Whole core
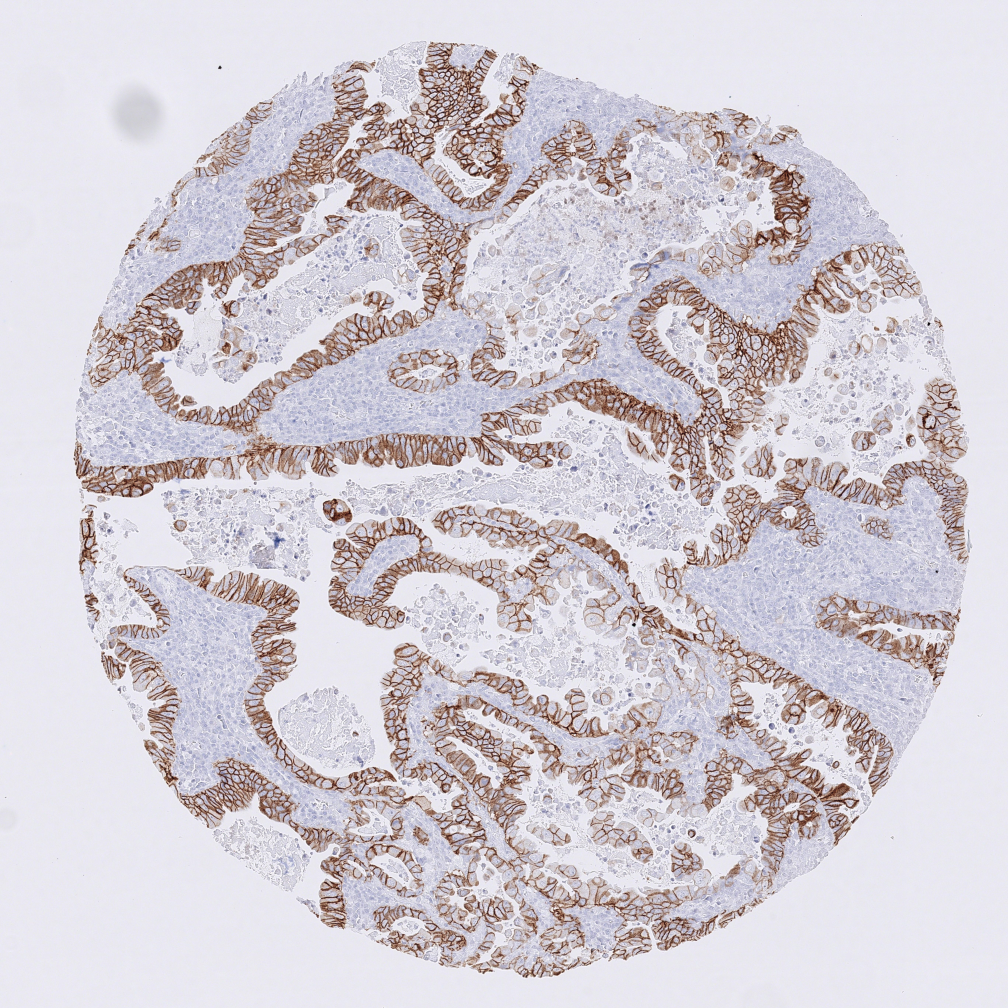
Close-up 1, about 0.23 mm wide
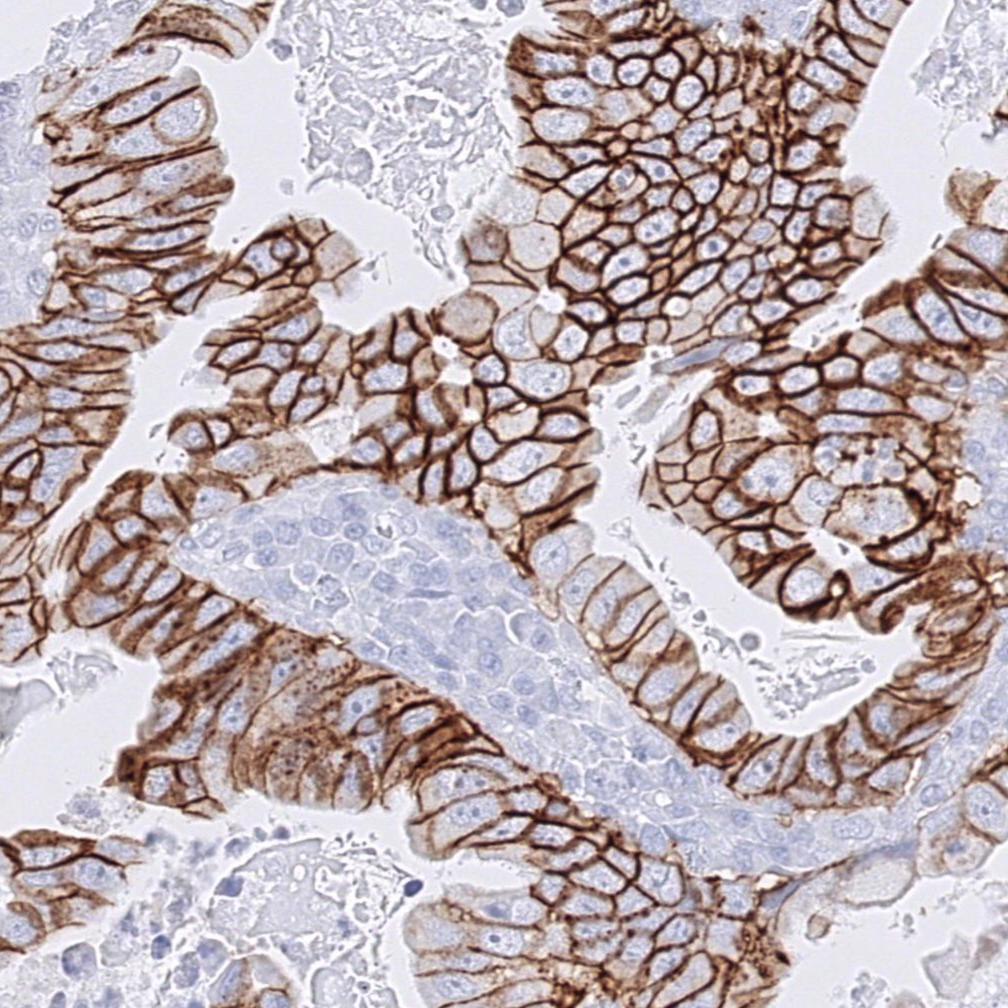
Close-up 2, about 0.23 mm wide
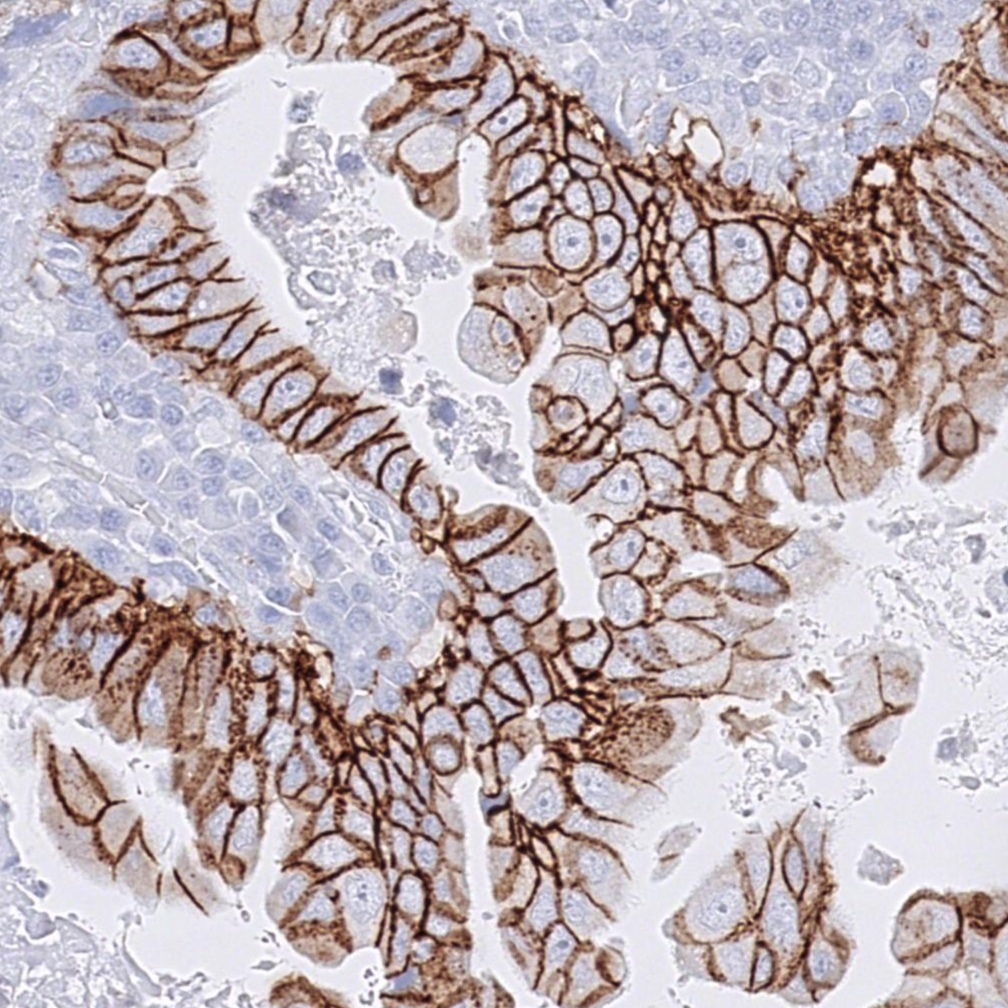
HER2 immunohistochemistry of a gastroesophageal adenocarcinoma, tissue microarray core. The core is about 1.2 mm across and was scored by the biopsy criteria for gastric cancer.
HER2 score: 3+
Interpretation: positive